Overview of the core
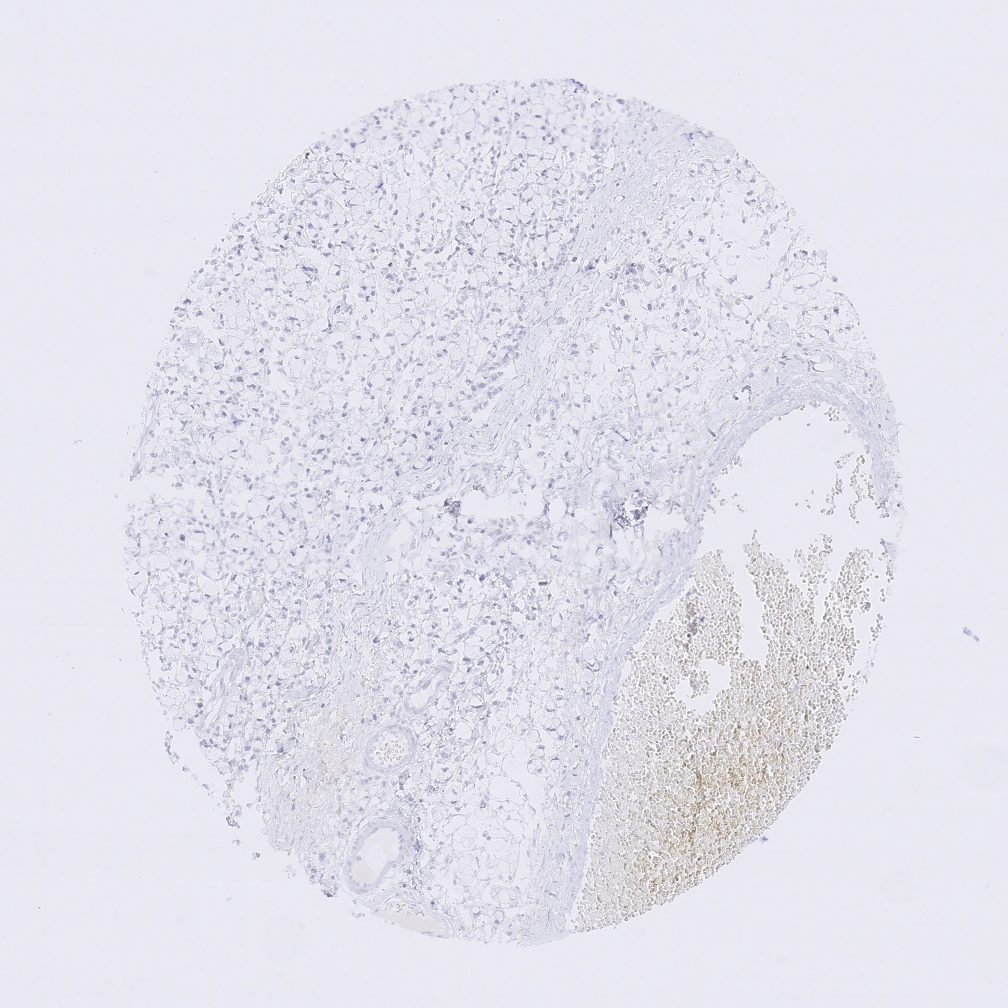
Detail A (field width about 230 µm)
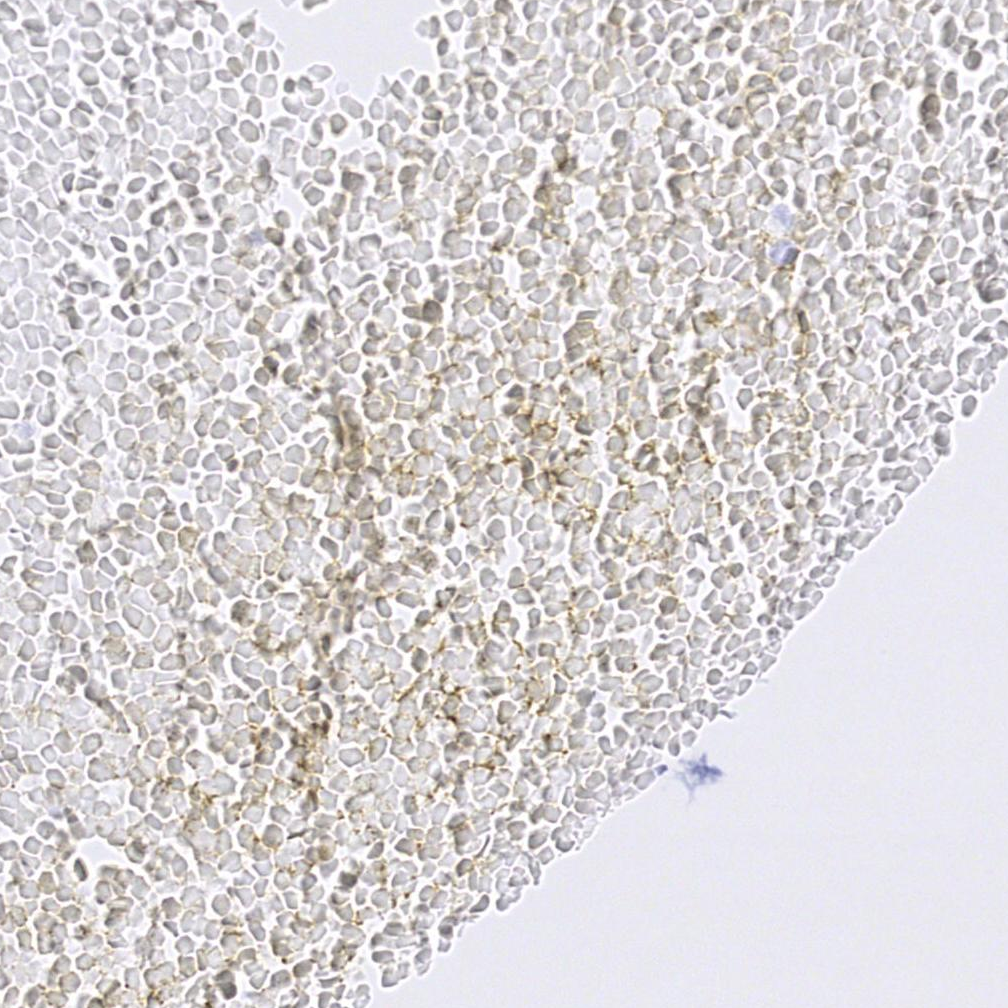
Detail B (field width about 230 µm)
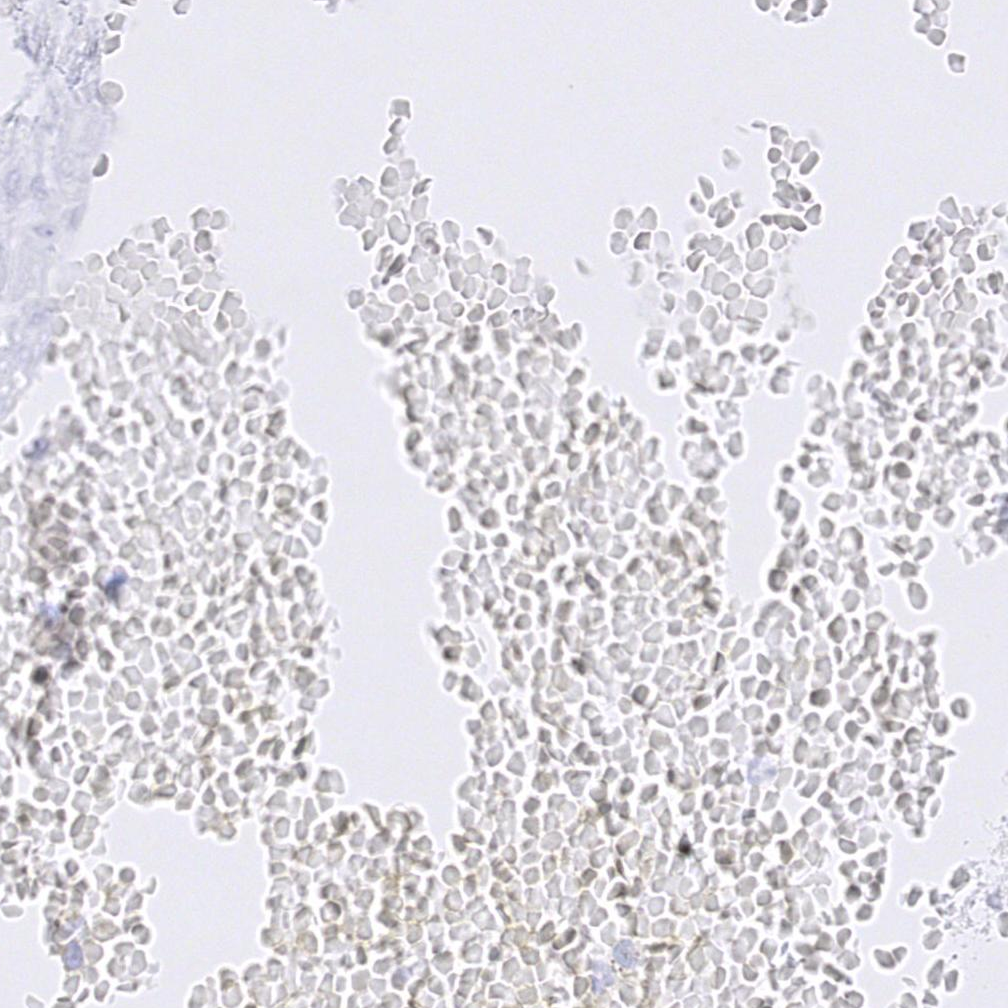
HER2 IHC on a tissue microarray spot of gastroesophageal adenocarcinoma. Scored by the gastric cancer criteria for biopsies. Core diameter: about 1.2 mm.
HER2 IHC score 0, negative.